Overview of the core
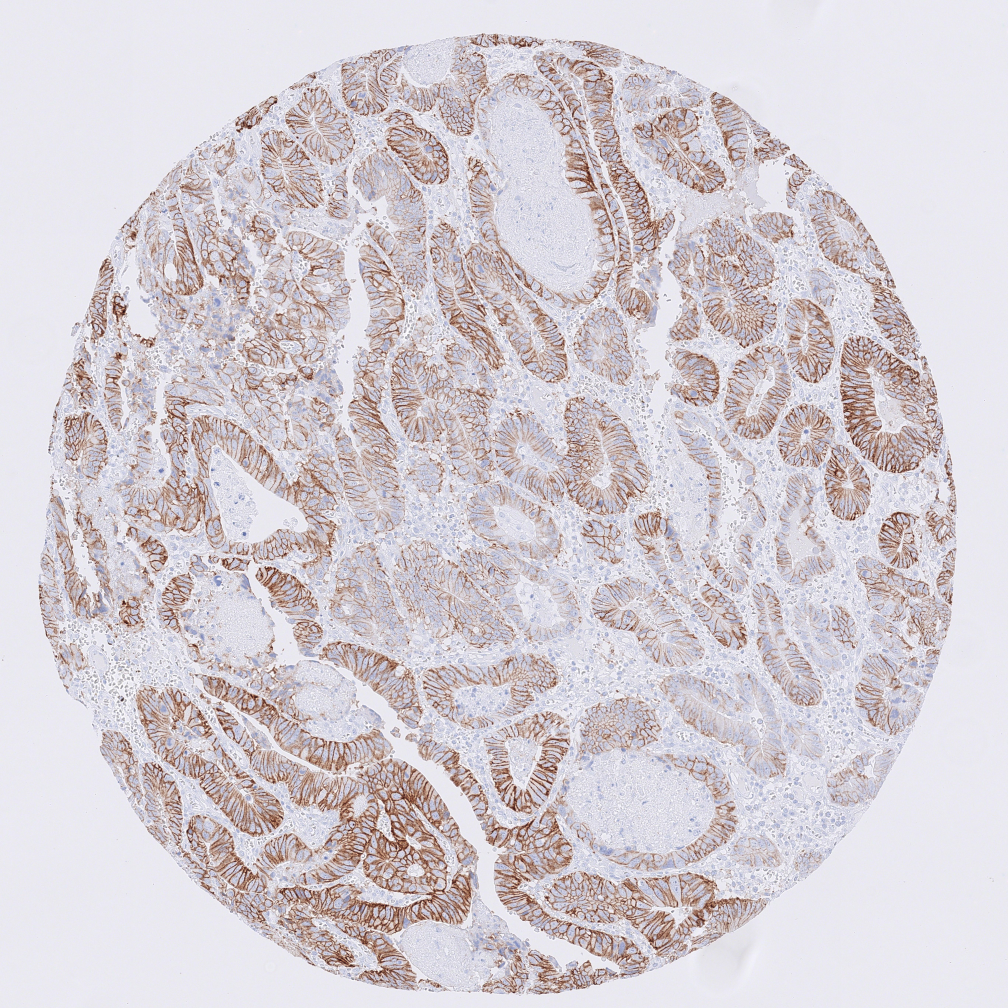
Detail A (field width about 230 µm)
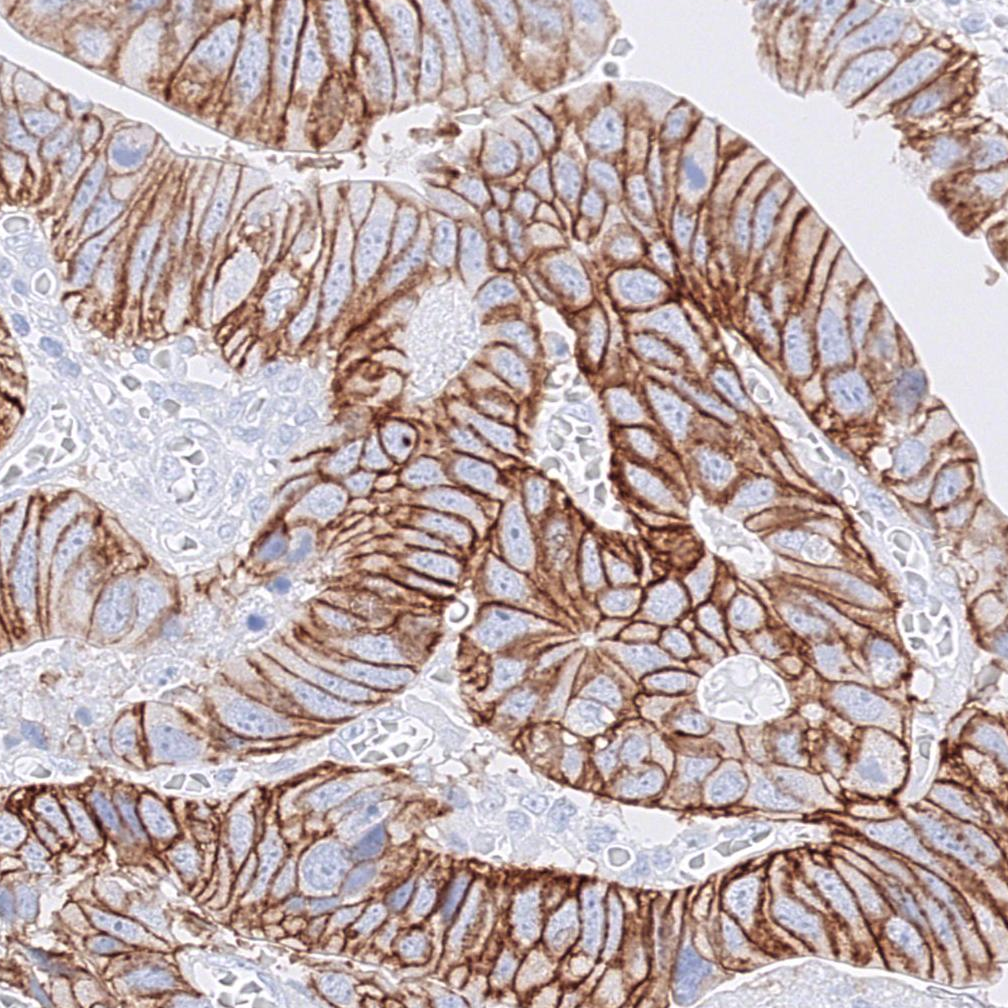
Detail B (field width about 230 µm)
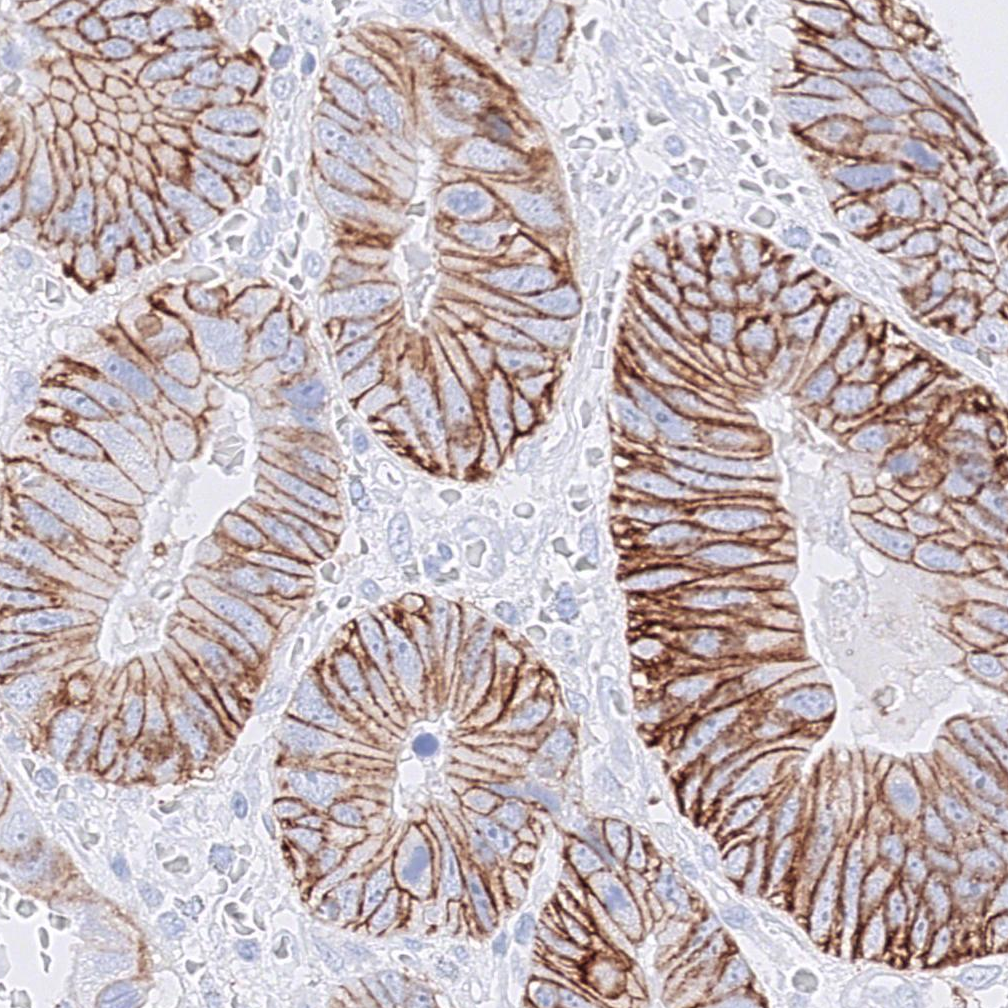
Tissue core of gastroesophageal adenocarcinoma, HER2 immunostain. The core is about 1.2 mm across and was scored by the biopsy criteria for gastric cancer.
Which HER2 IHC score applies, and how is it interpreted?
HER2 IHC score: 3+ (positive).